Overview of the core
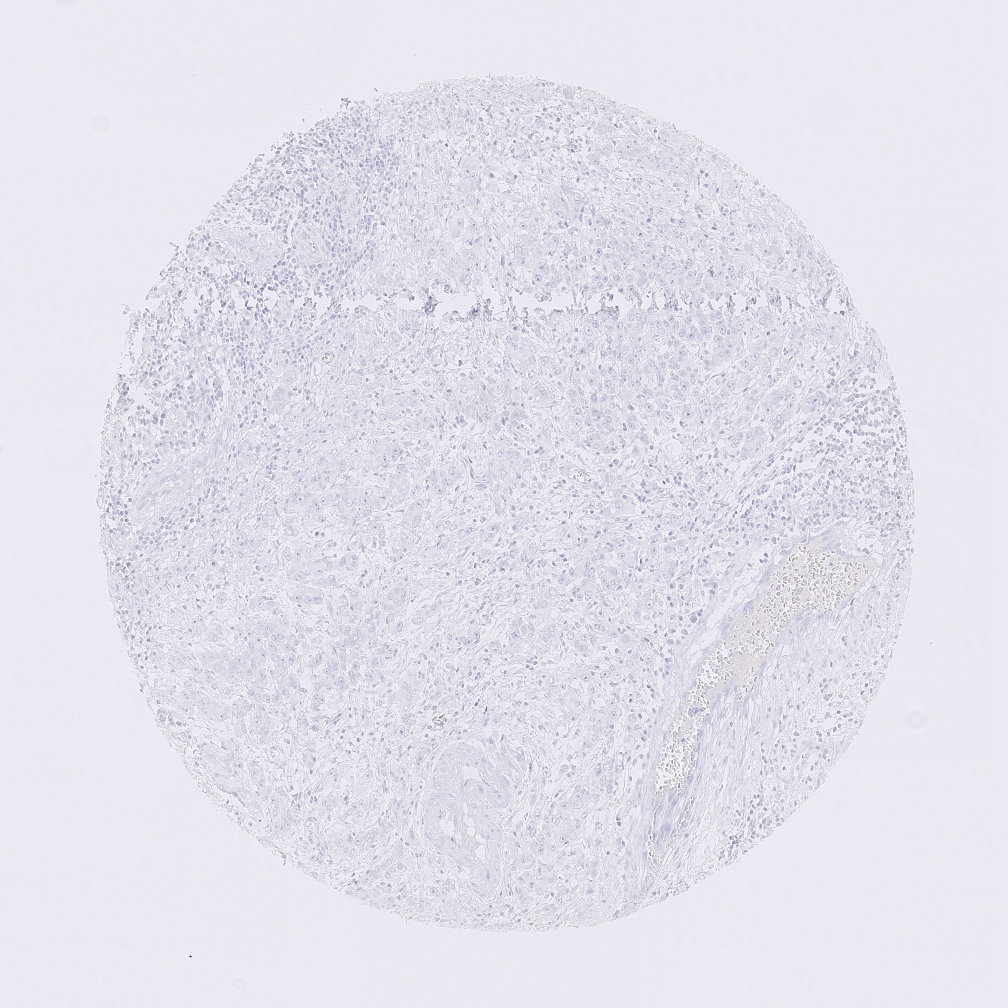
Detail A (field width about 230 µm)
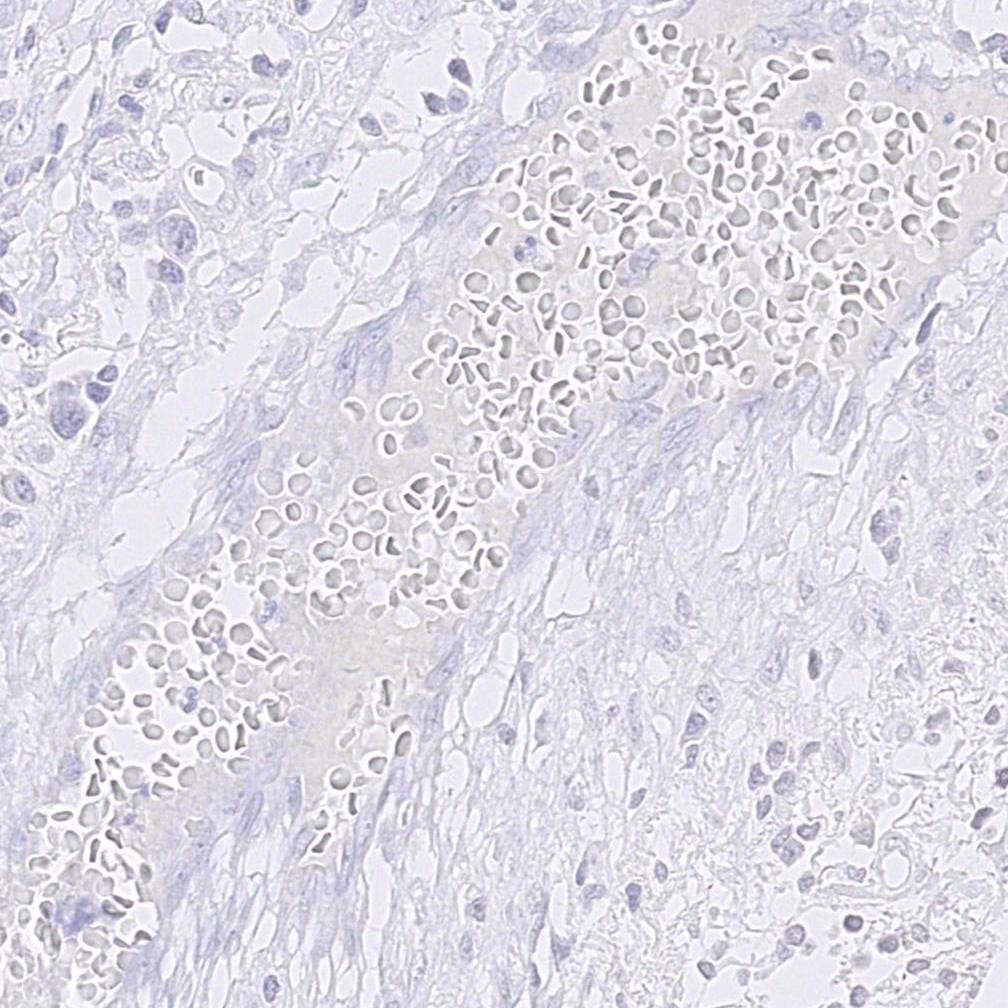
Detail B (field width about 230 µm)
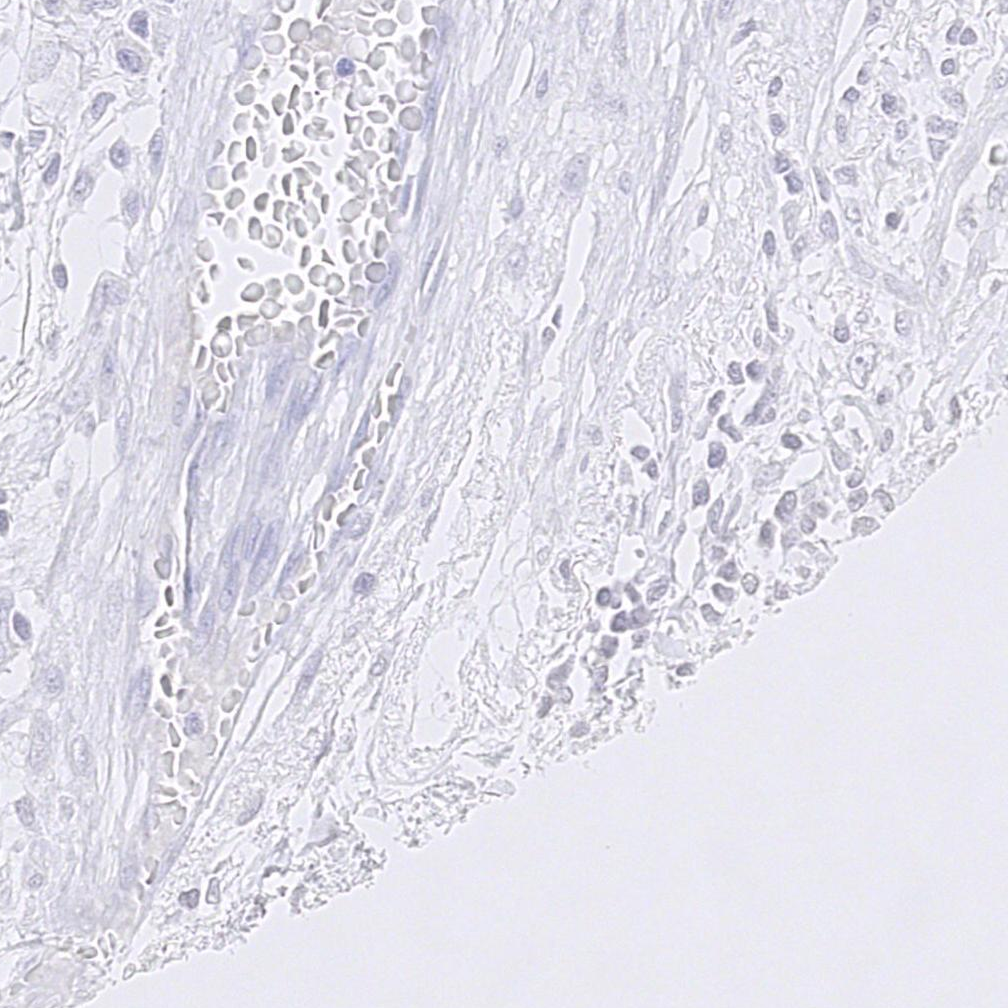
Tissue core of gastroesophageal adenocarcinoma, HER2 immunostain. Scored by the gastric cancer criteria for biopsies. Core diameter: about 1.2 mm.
HER2 IHC score: 0
Interpretation: negative